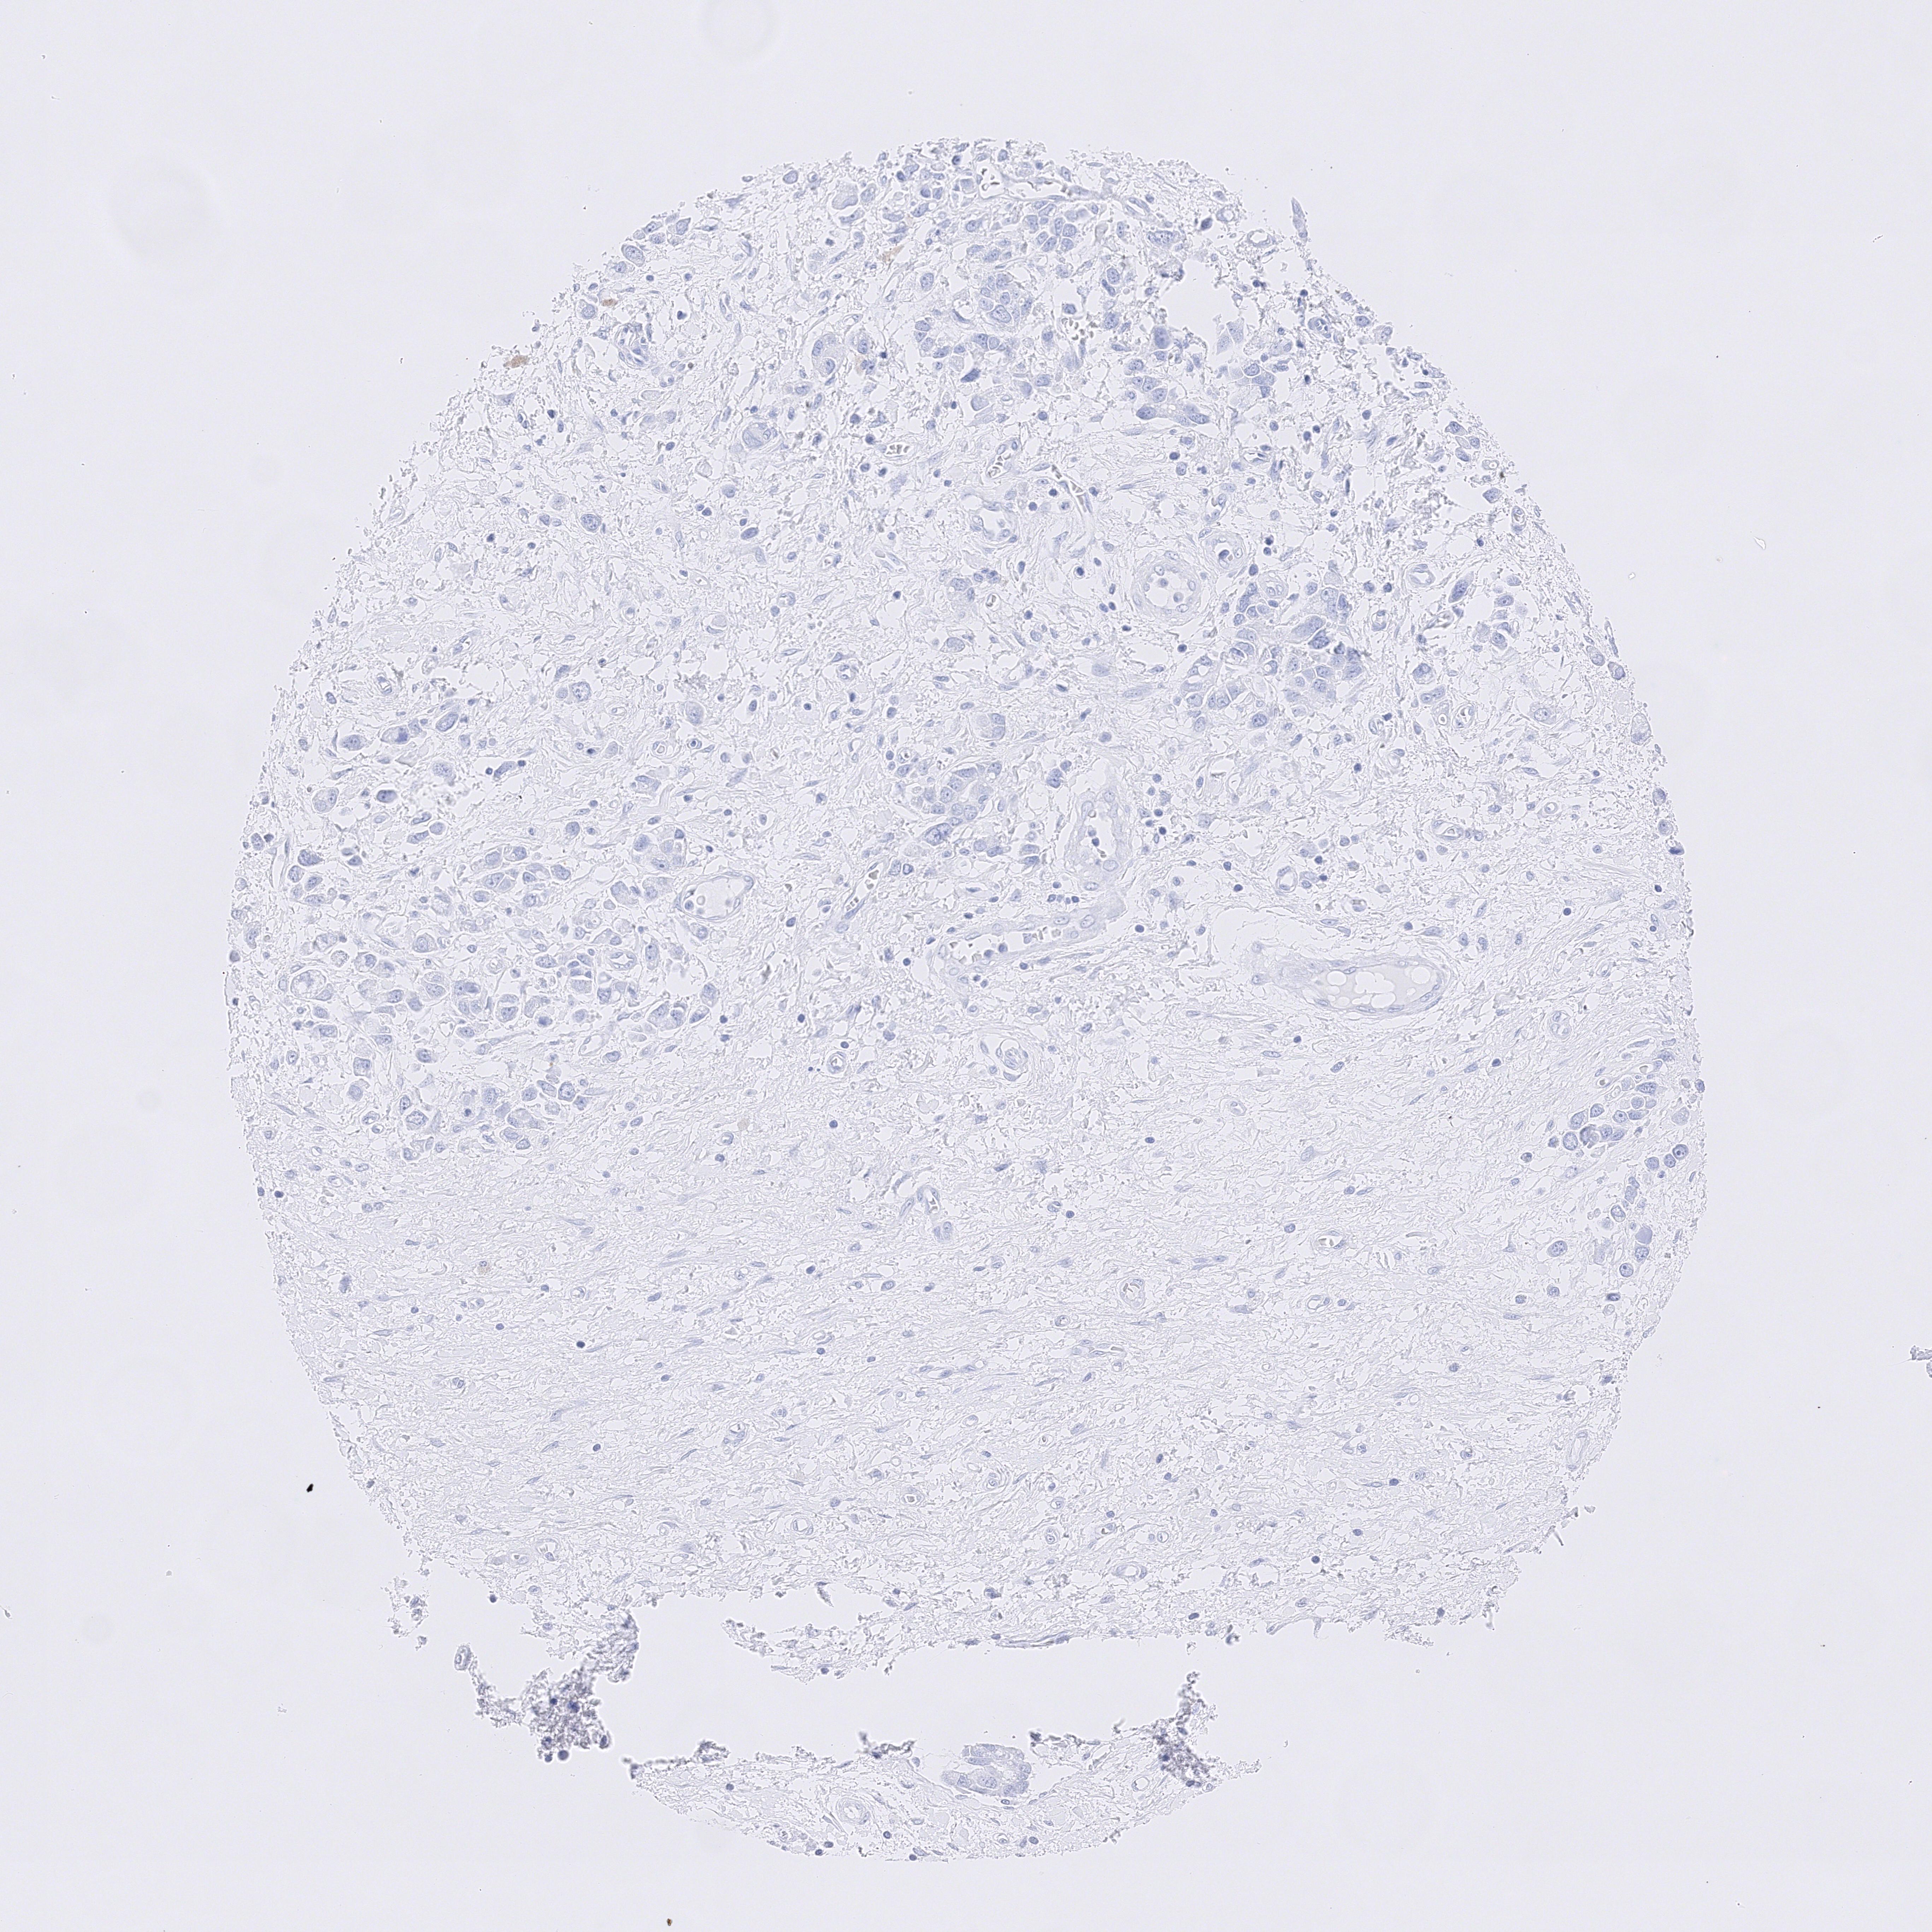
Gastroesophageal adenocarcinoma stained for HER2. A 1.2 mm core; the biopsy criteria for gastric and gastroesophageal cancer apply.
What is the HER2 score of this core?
HER2 score: 0 (negative).